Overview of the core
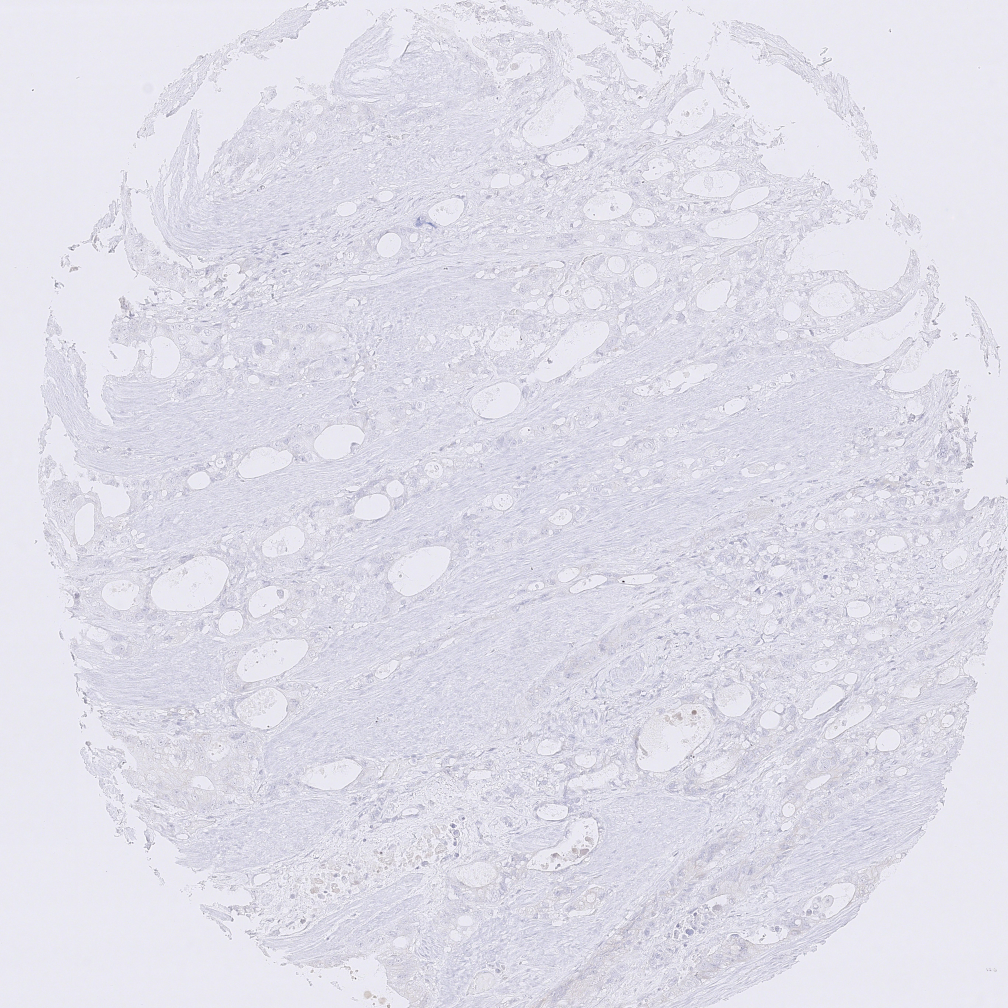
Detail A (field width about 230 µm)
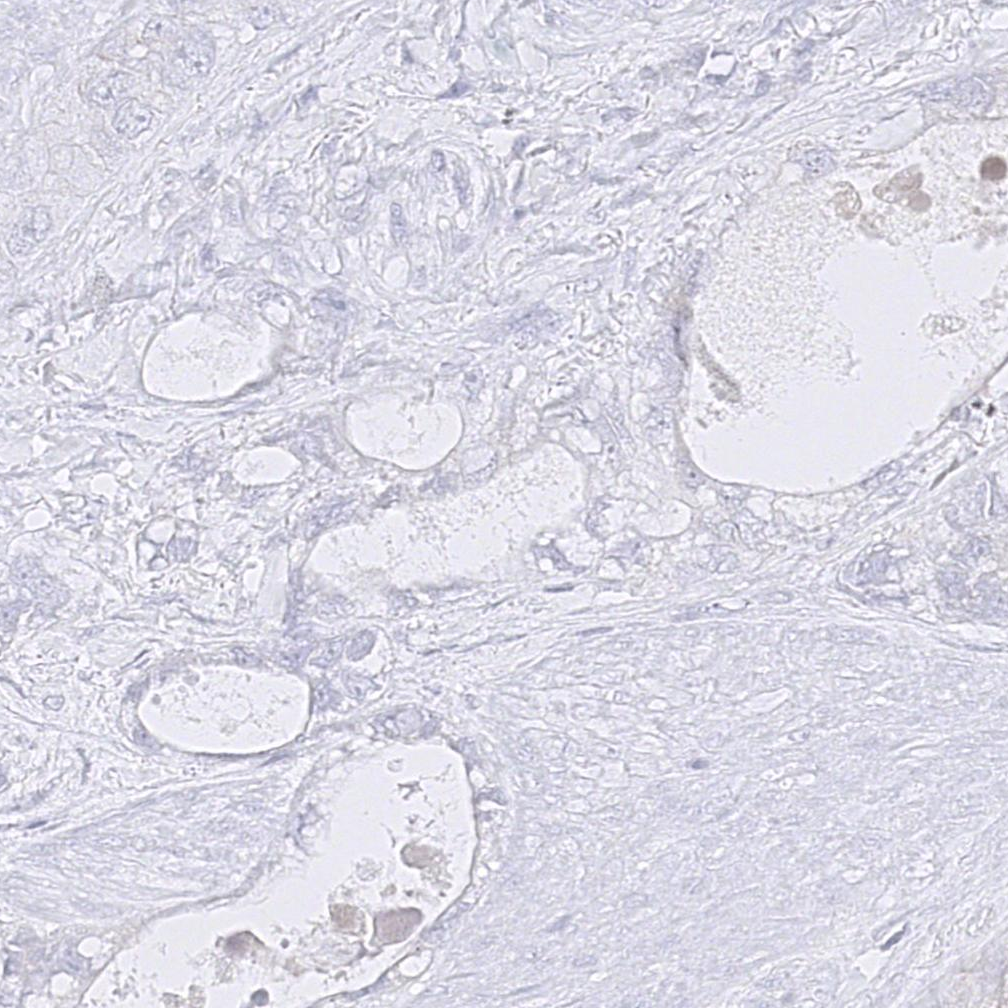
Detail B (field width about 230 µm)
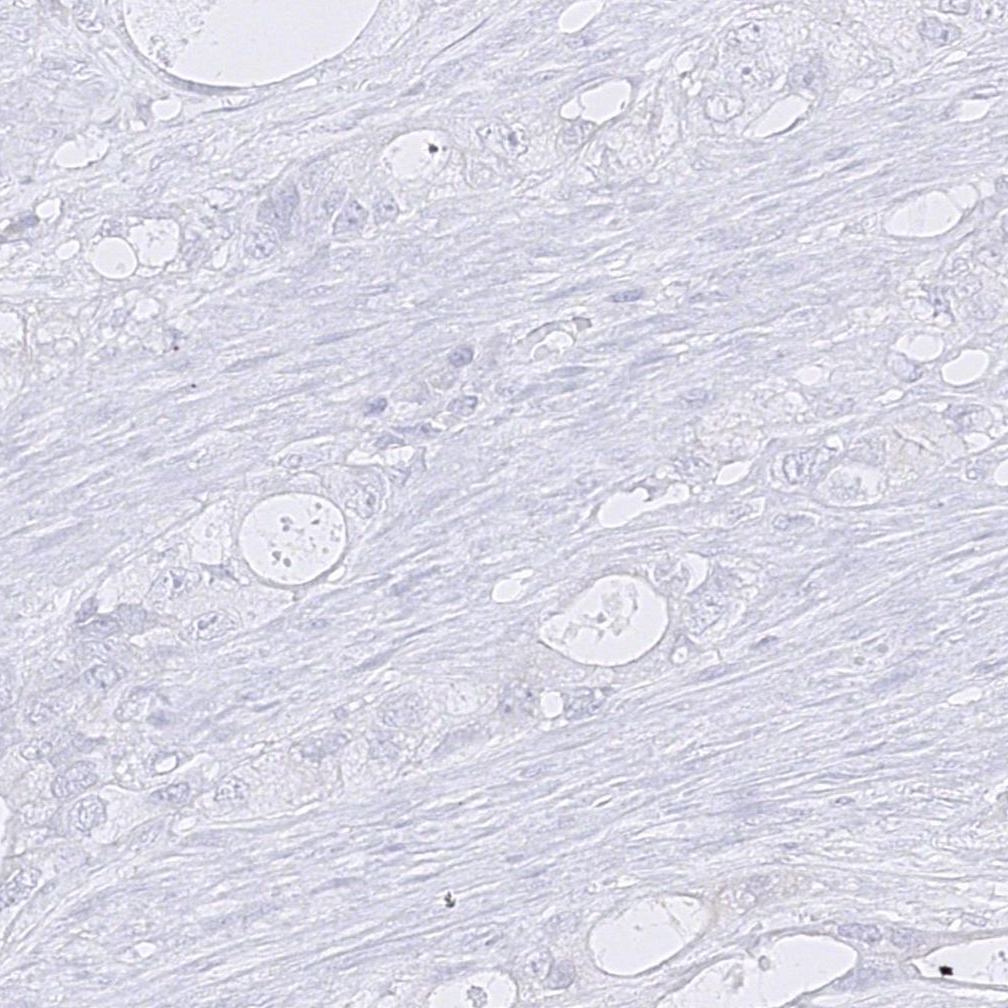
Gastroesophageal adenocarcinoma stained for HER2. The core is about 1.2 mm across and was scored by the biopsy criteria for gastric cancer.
IHC score: 0
Interpretation: negative